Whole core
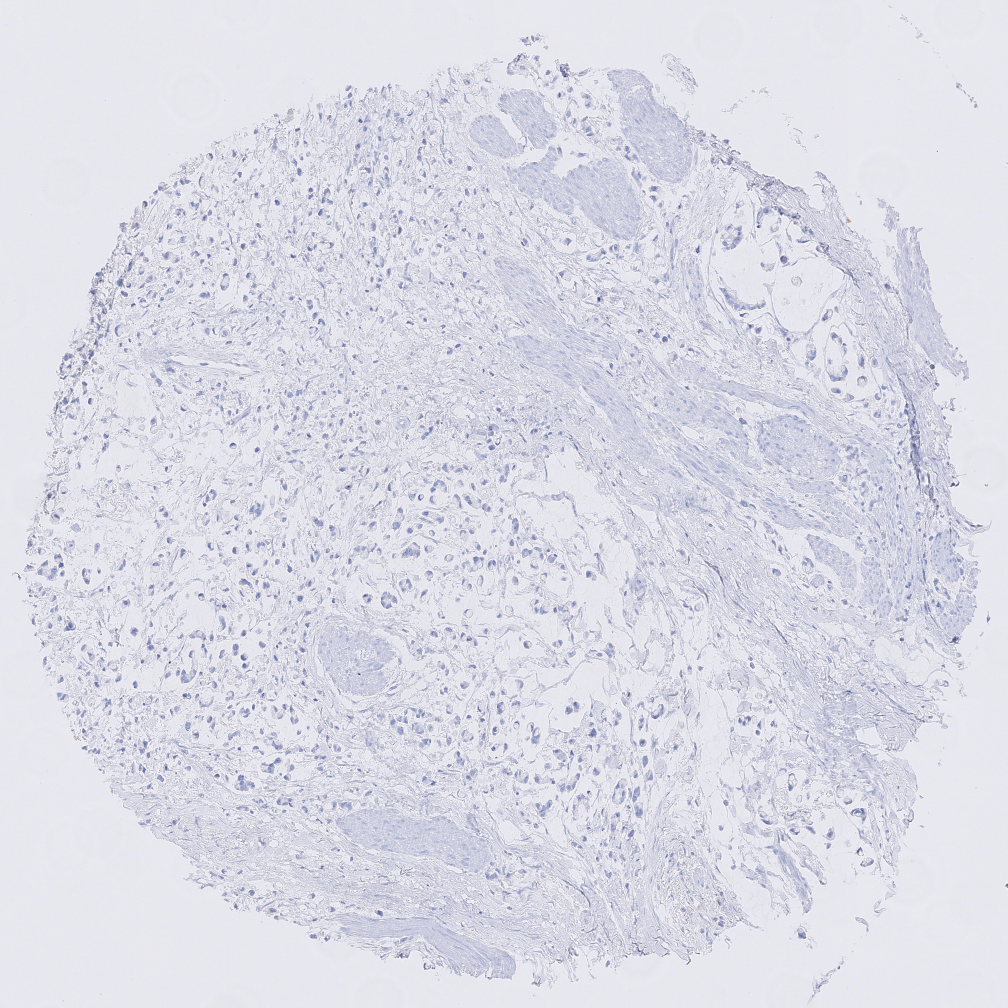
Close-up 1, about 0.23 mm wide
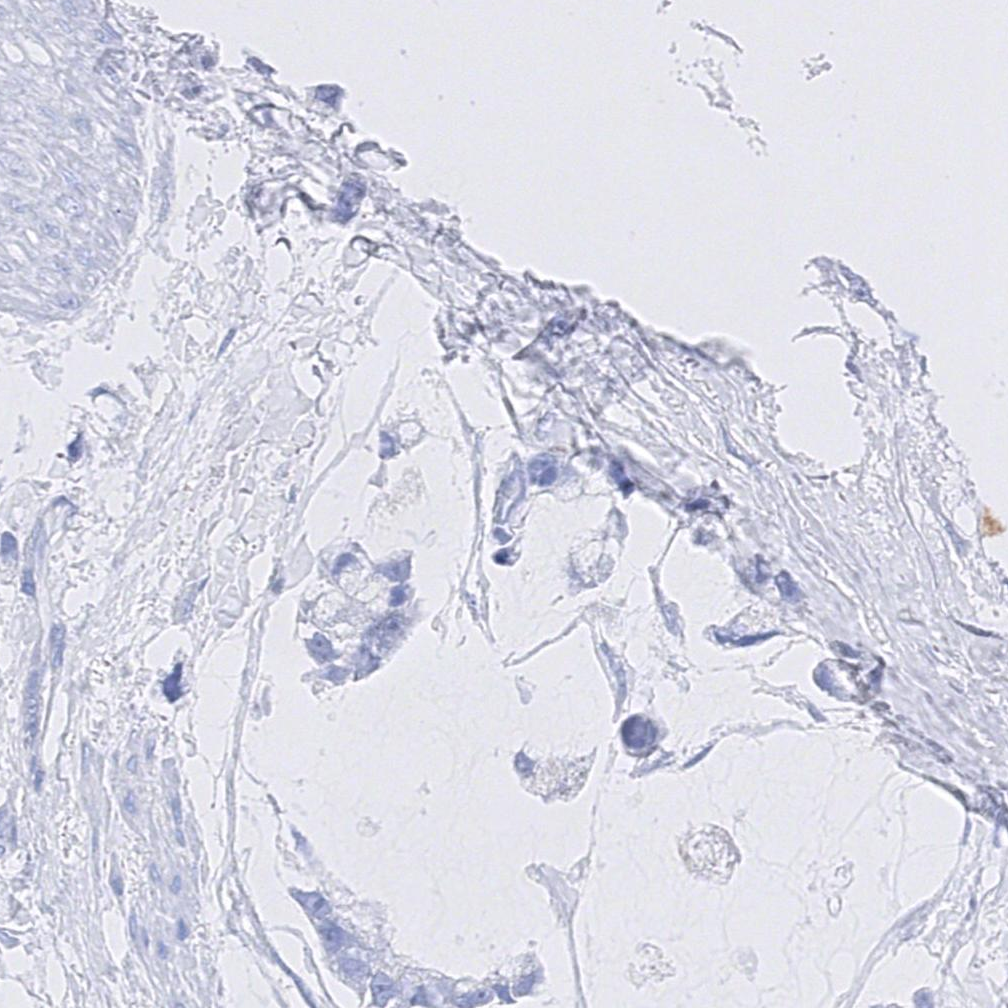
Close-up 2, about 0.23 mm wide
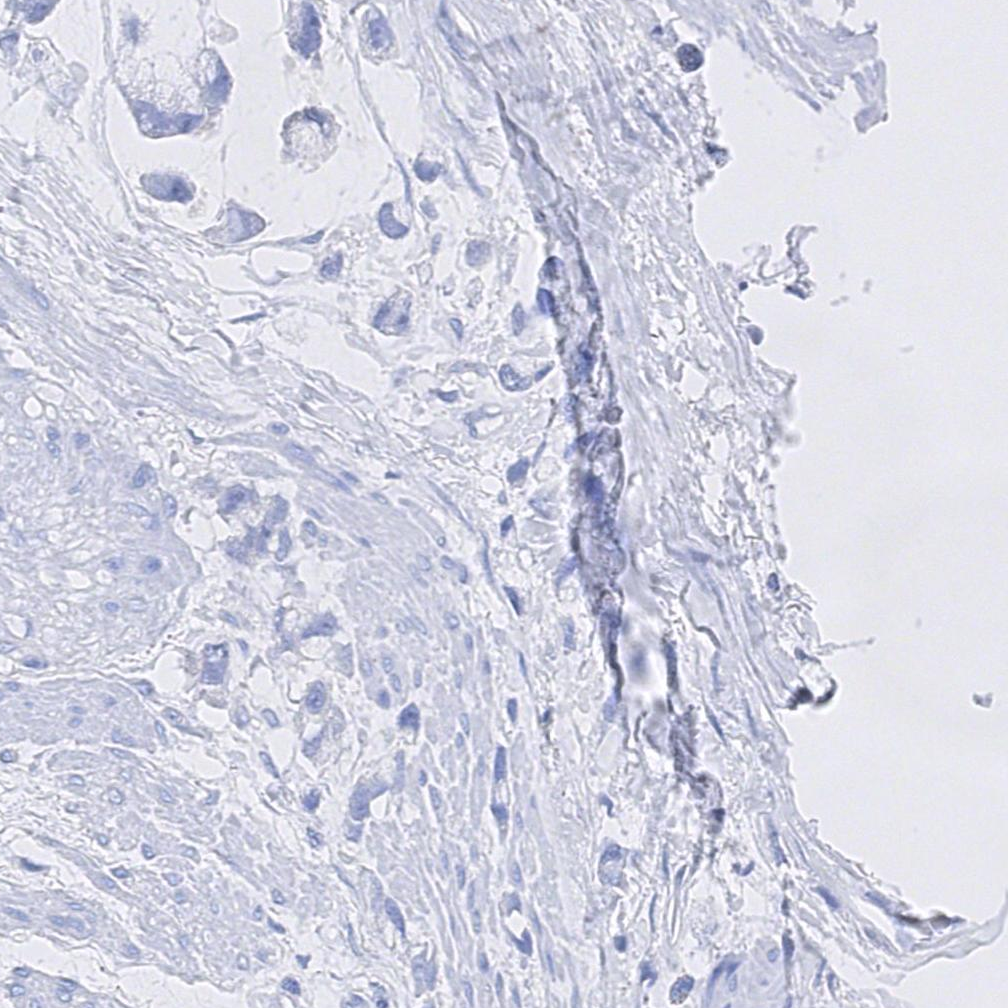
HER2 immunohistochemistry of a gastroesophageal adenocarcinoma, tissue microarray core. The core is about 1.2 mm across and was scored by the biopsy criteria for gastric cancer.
{"her2_status": "negative"}